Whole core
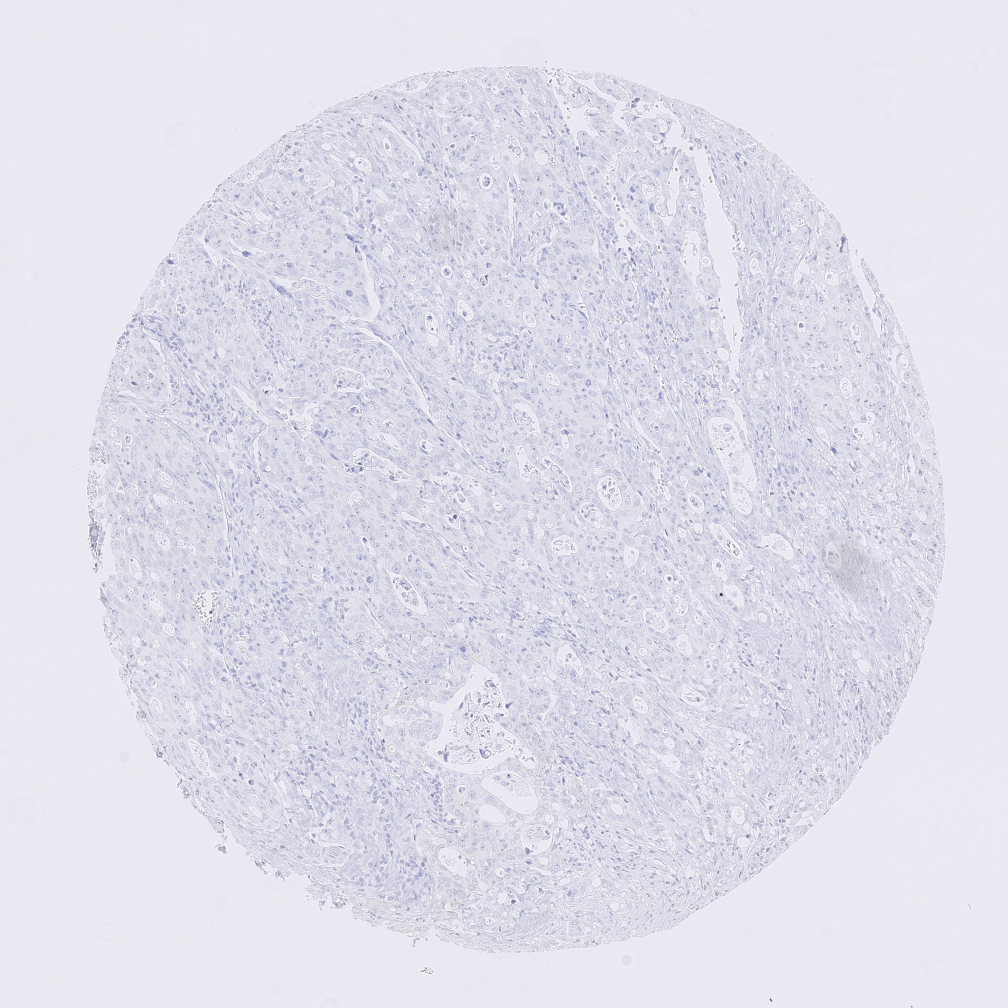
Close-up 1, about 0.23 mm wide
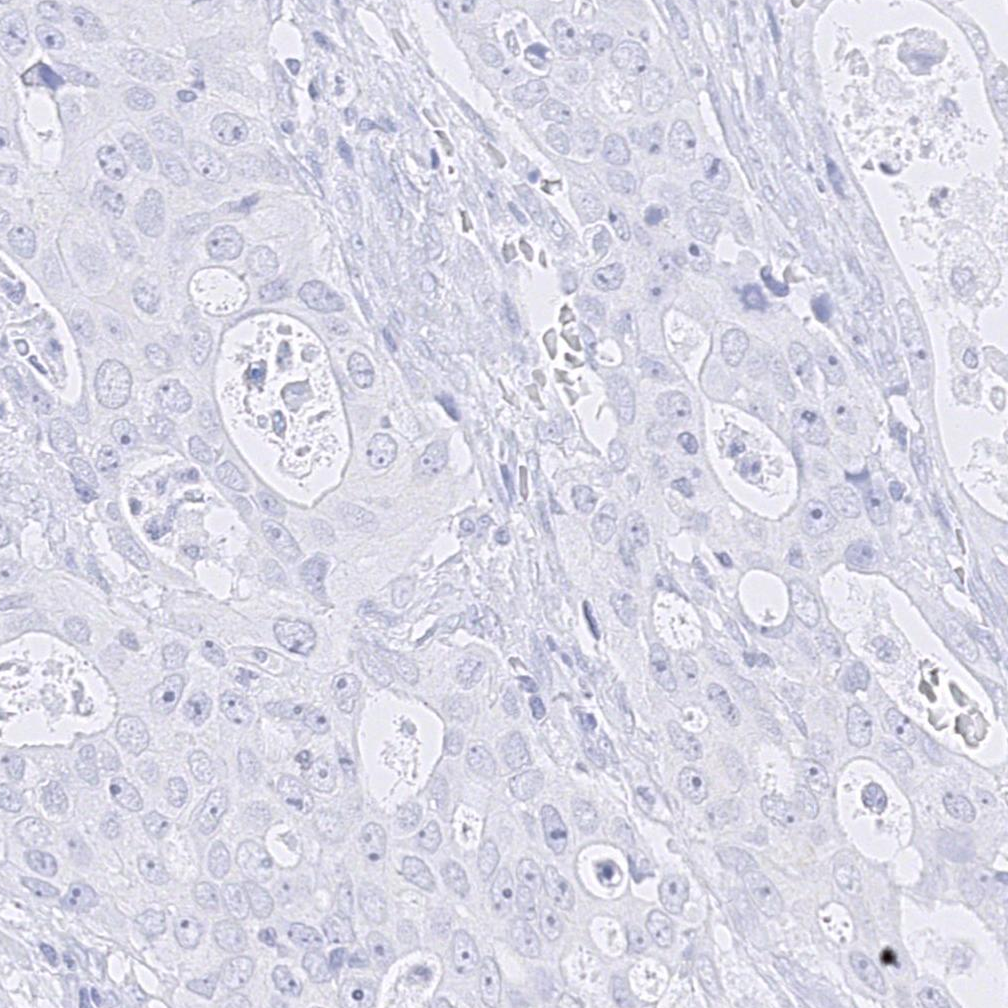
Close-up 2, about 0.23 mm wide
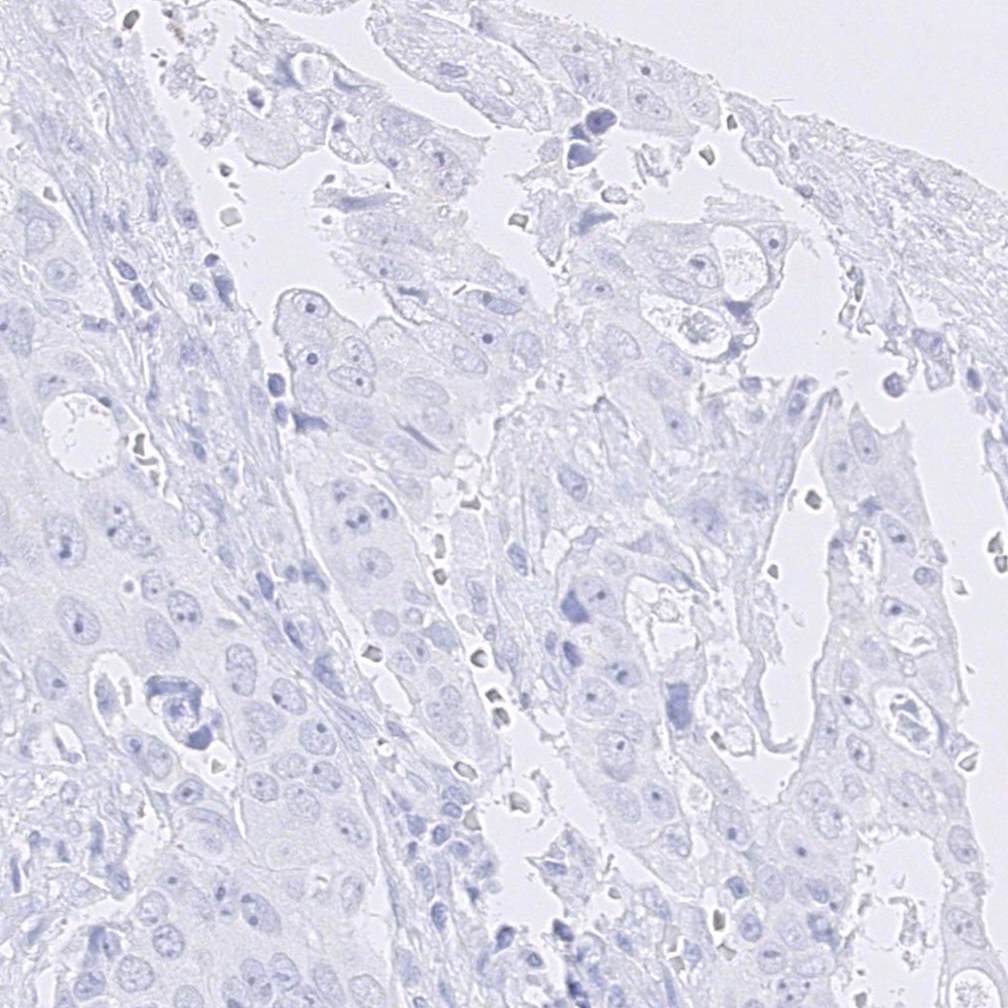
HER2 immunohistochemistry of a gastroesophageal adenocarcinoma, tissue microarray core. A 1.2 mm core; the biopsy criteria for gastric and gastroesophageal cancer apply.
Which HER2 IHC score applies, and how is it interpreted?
HER2 score: 0, negative. This score means no group of 5 or more tumor cells with membrane staining.